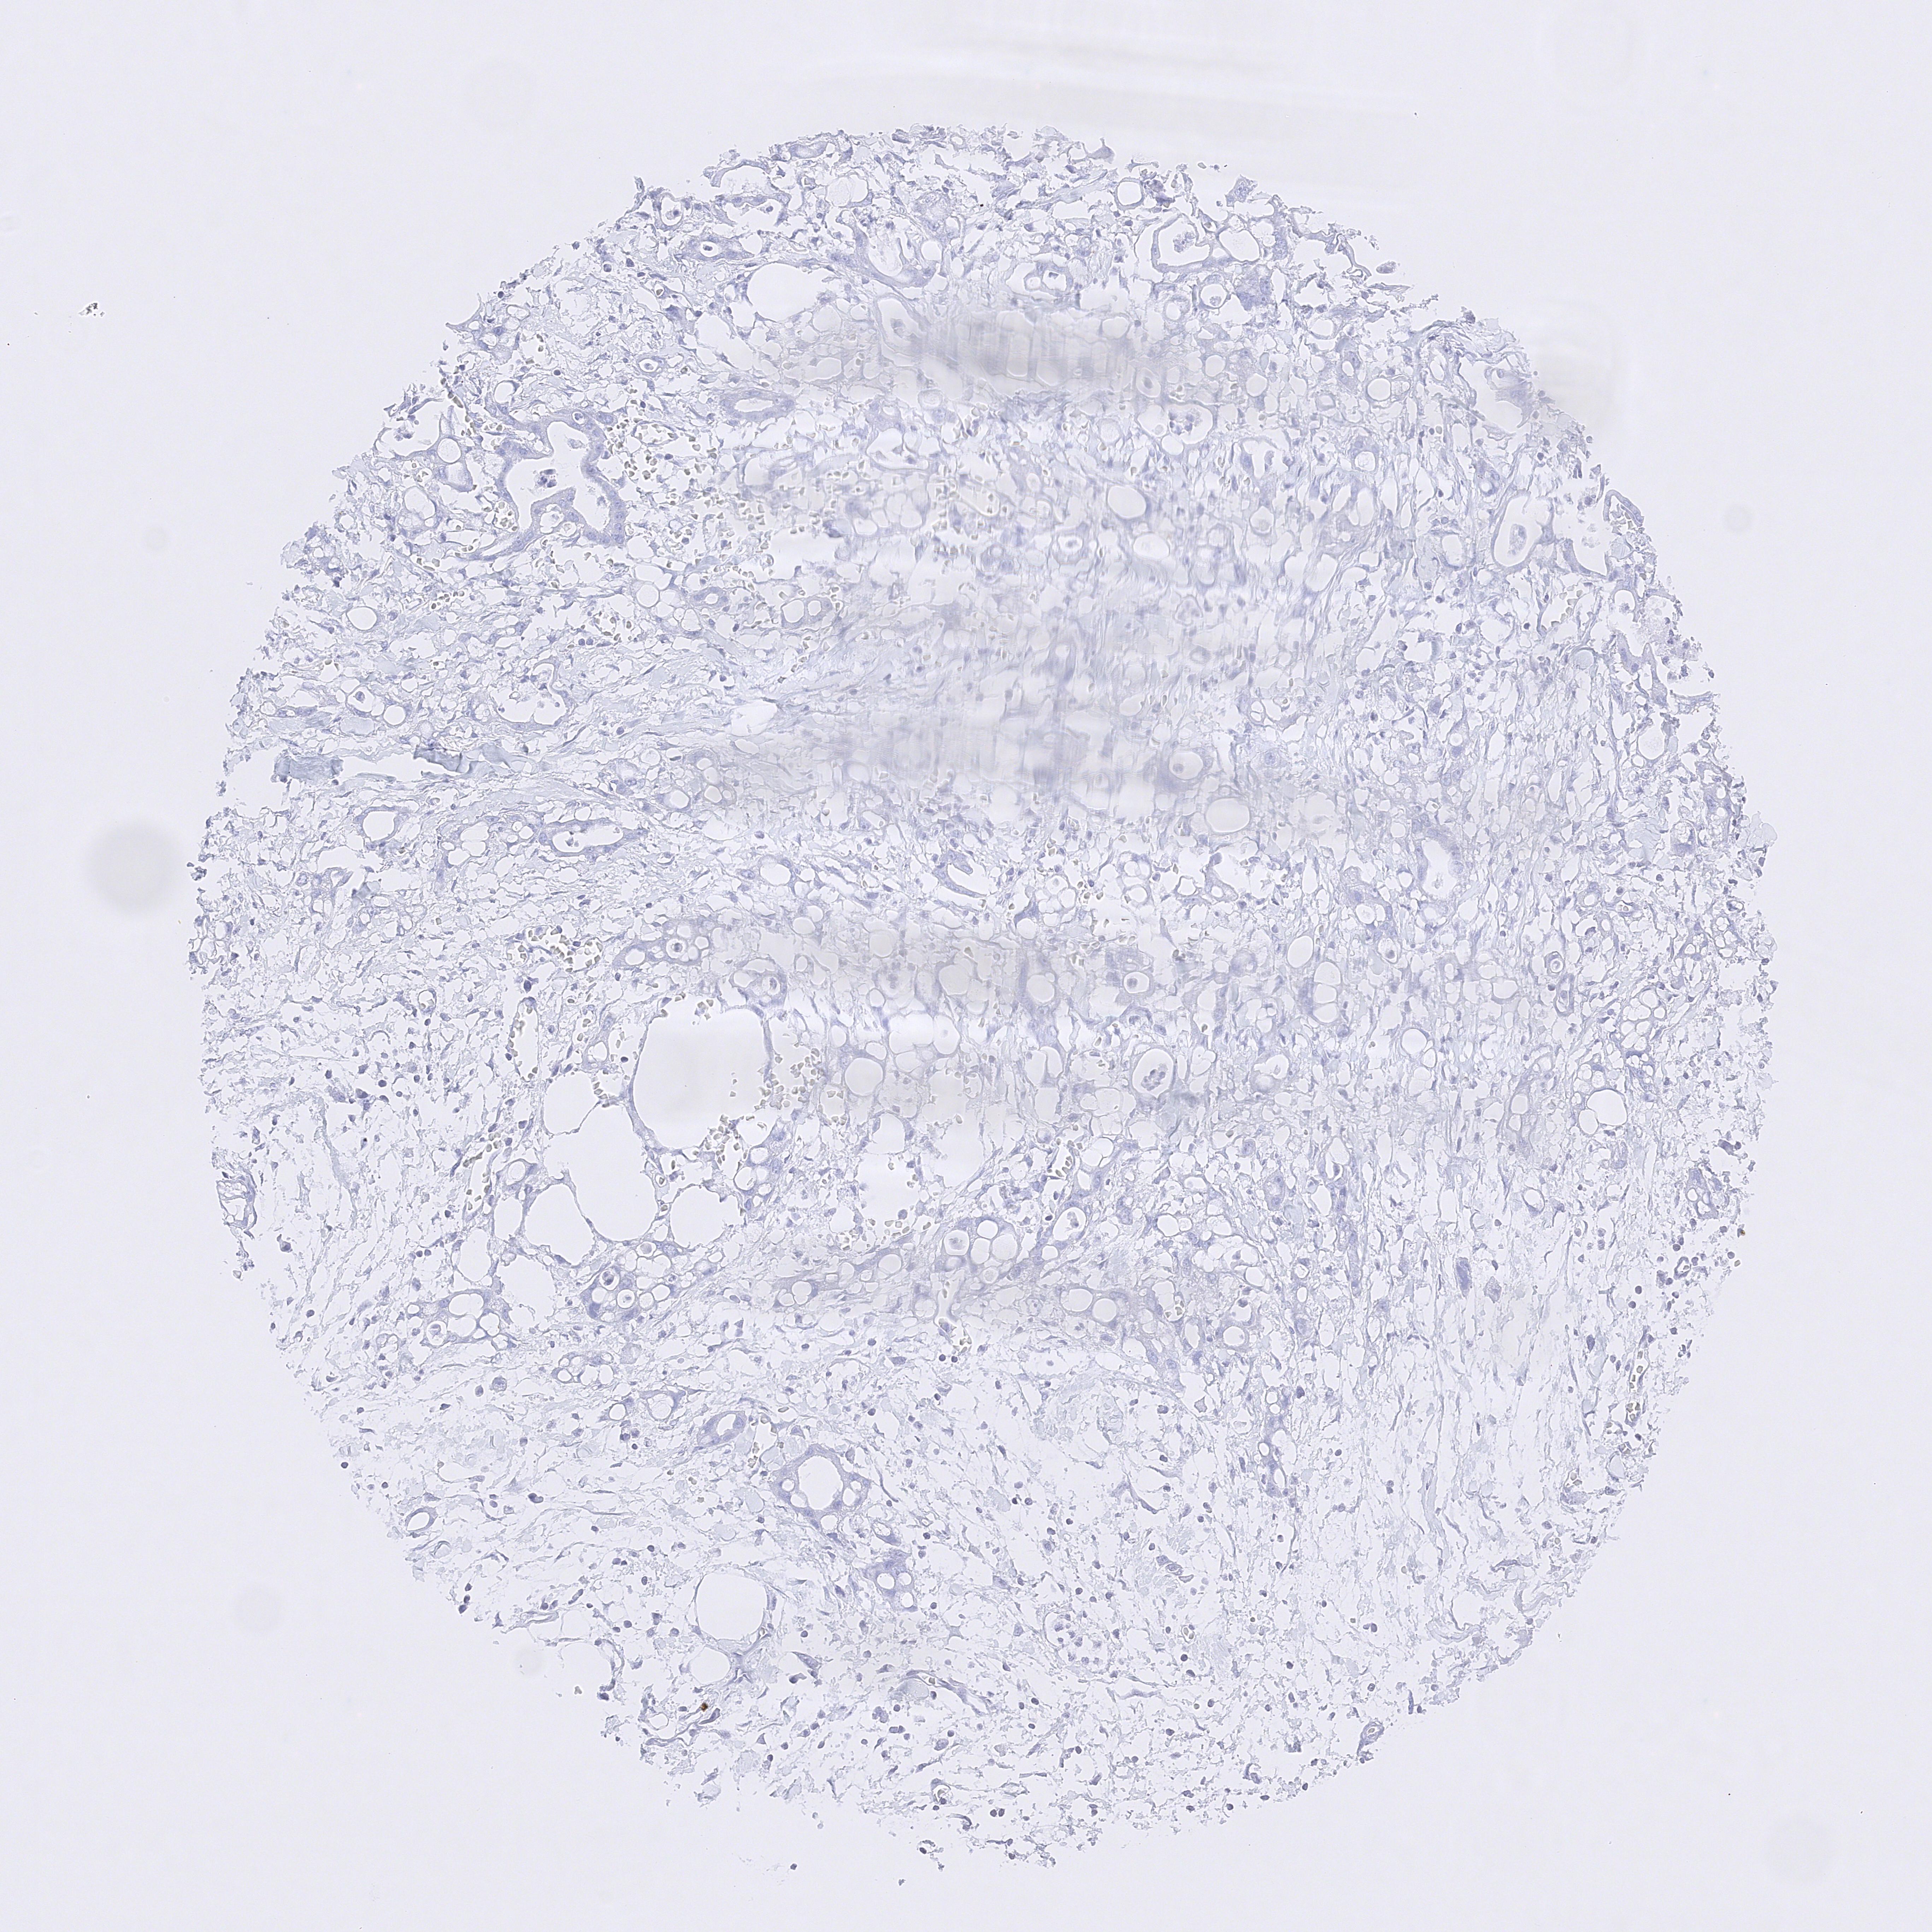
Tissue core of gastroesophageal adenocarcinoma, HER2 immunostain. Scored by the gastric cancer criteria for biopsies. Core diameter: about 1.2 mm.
{"her2_ihc_score": "0", "interpretation": "negative"}